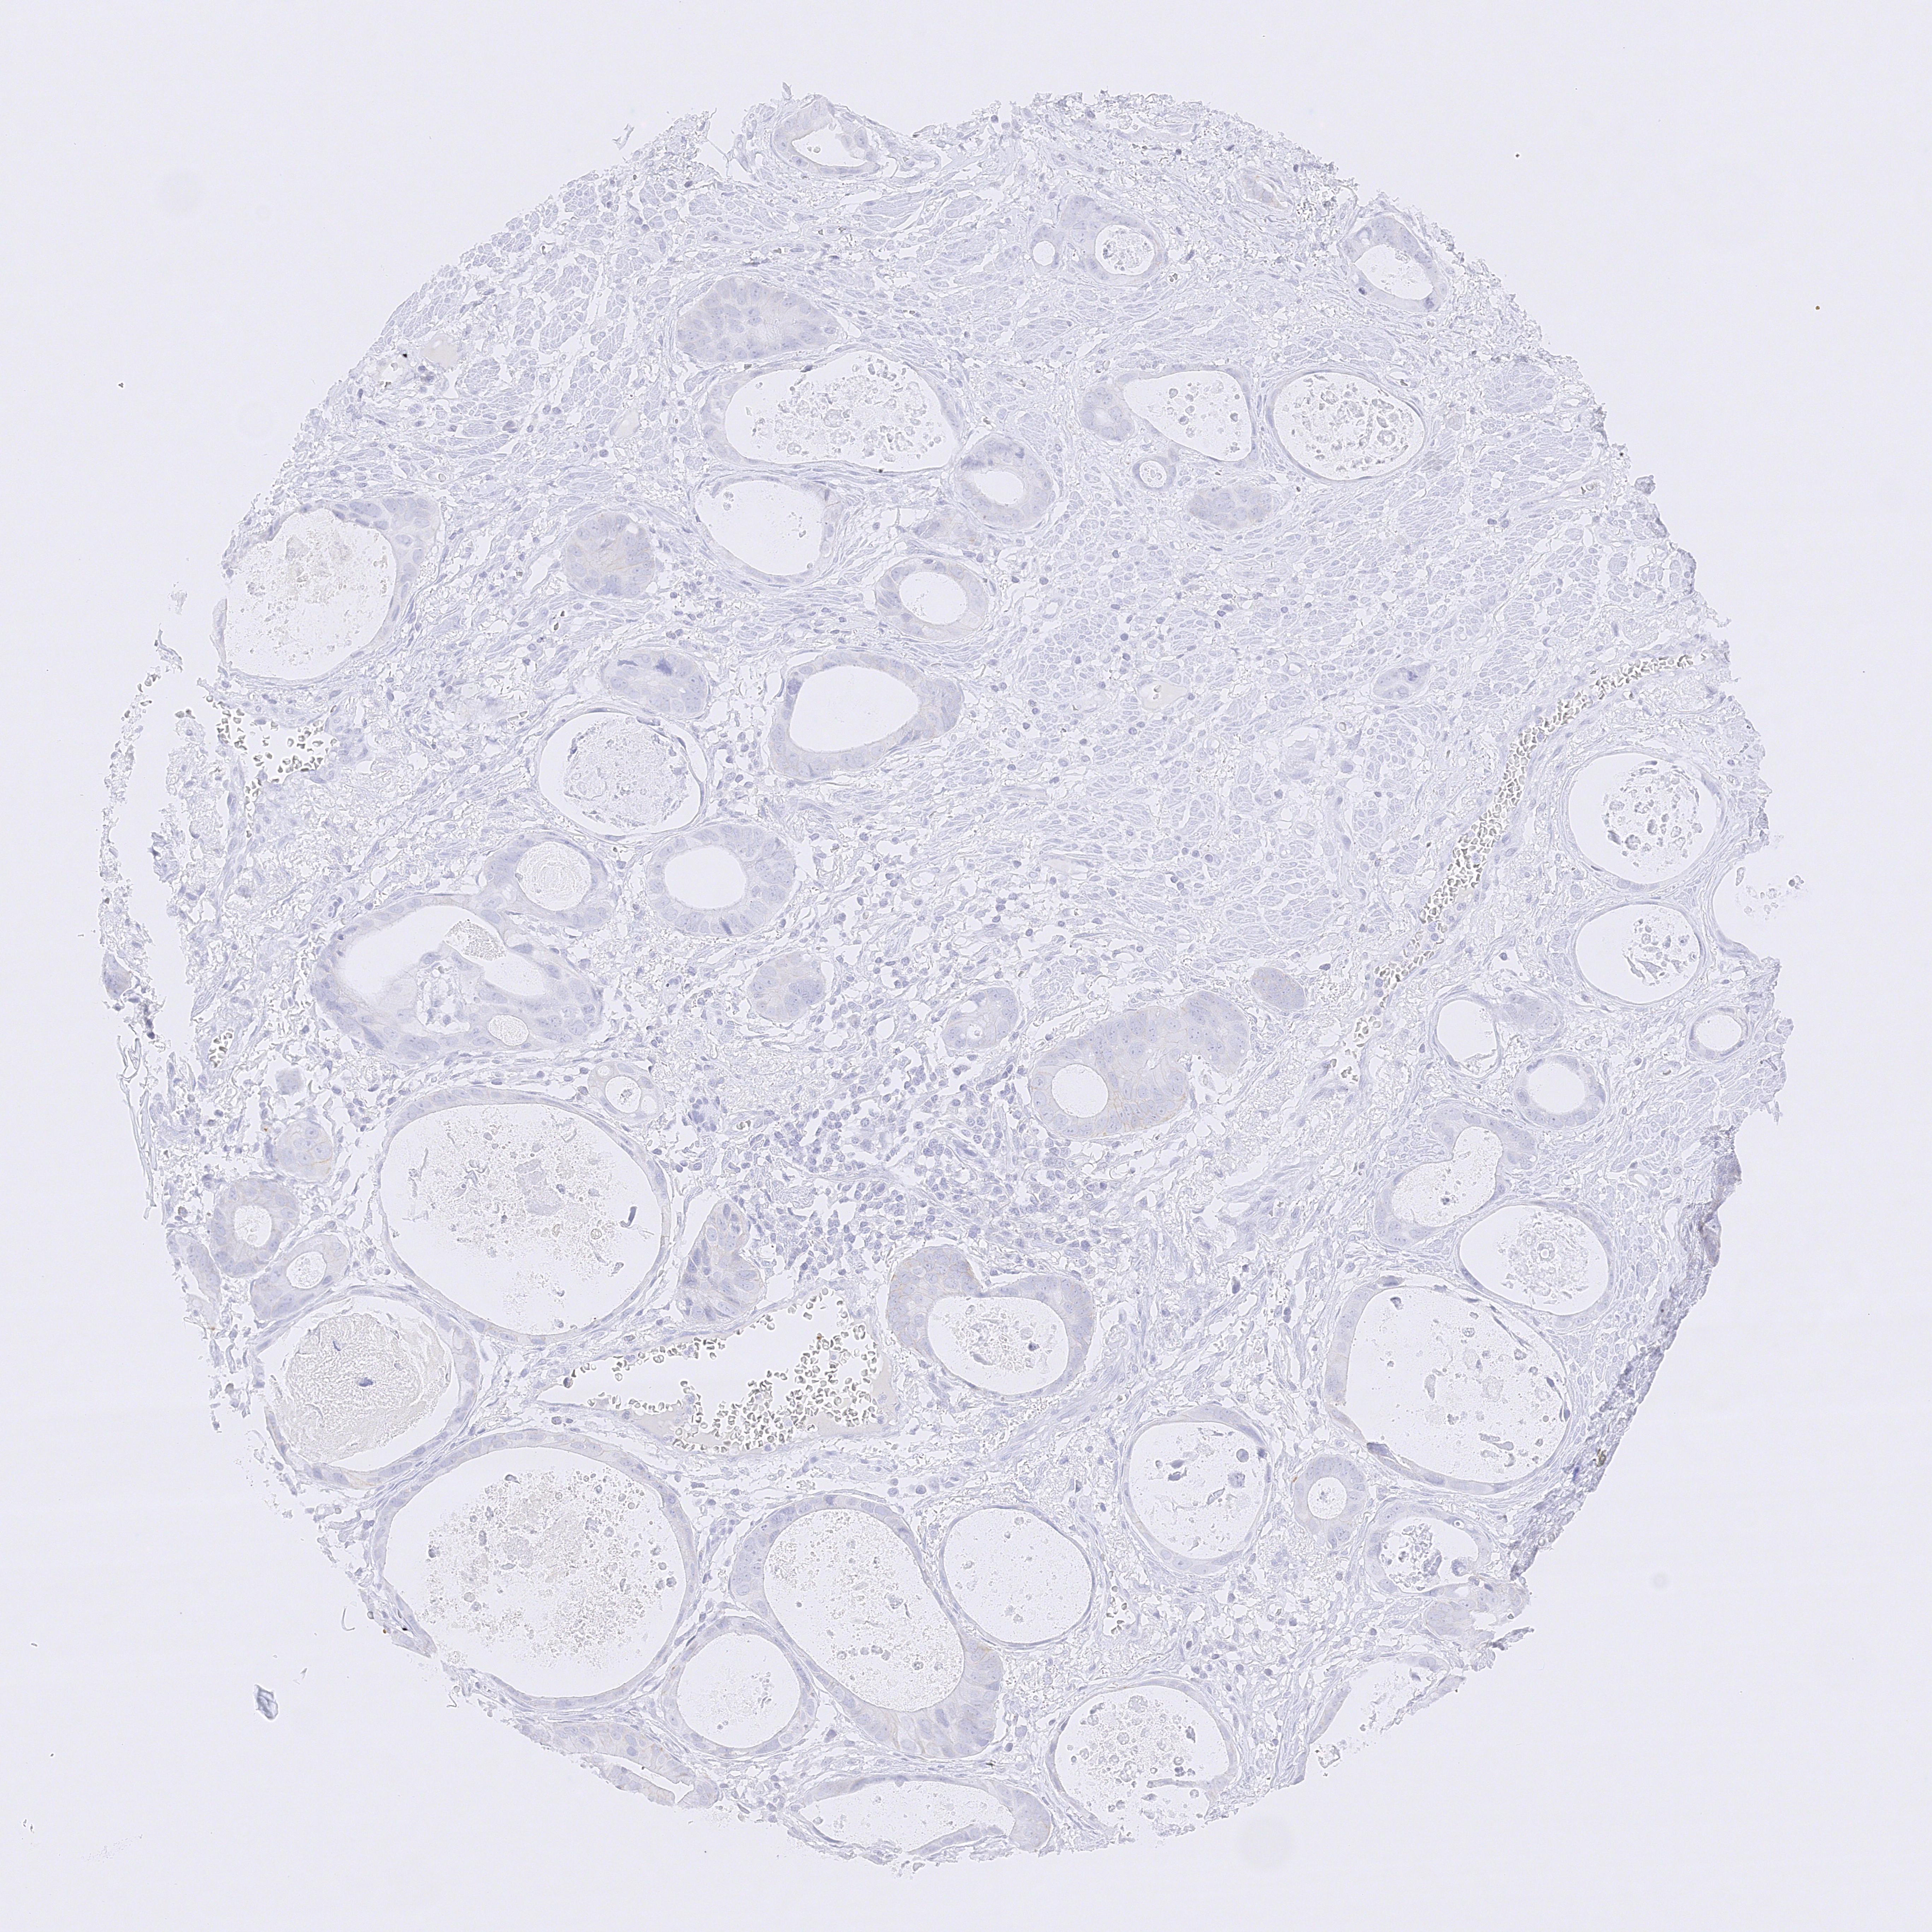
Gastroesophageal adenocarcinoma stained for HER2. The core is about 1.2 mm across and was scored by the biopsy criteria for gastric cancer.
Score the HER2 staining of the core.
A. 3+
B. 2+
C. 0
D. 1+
C. 0